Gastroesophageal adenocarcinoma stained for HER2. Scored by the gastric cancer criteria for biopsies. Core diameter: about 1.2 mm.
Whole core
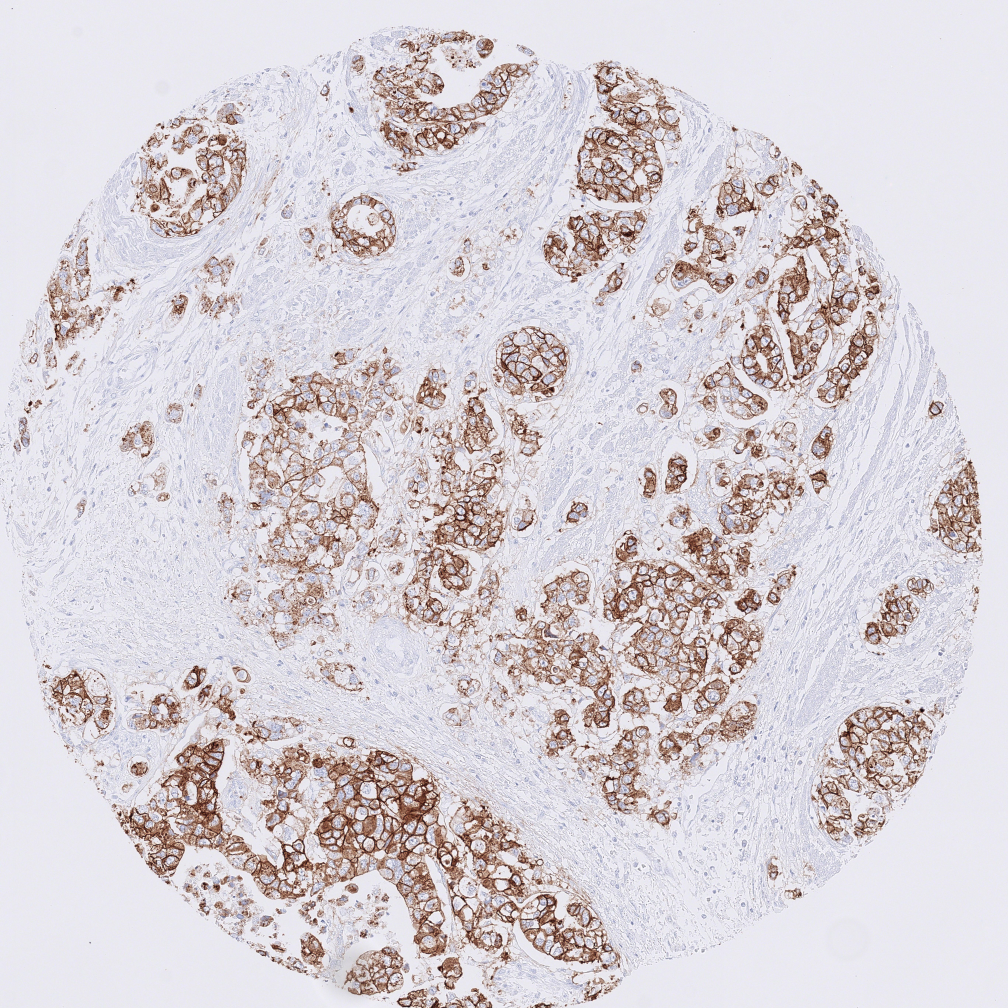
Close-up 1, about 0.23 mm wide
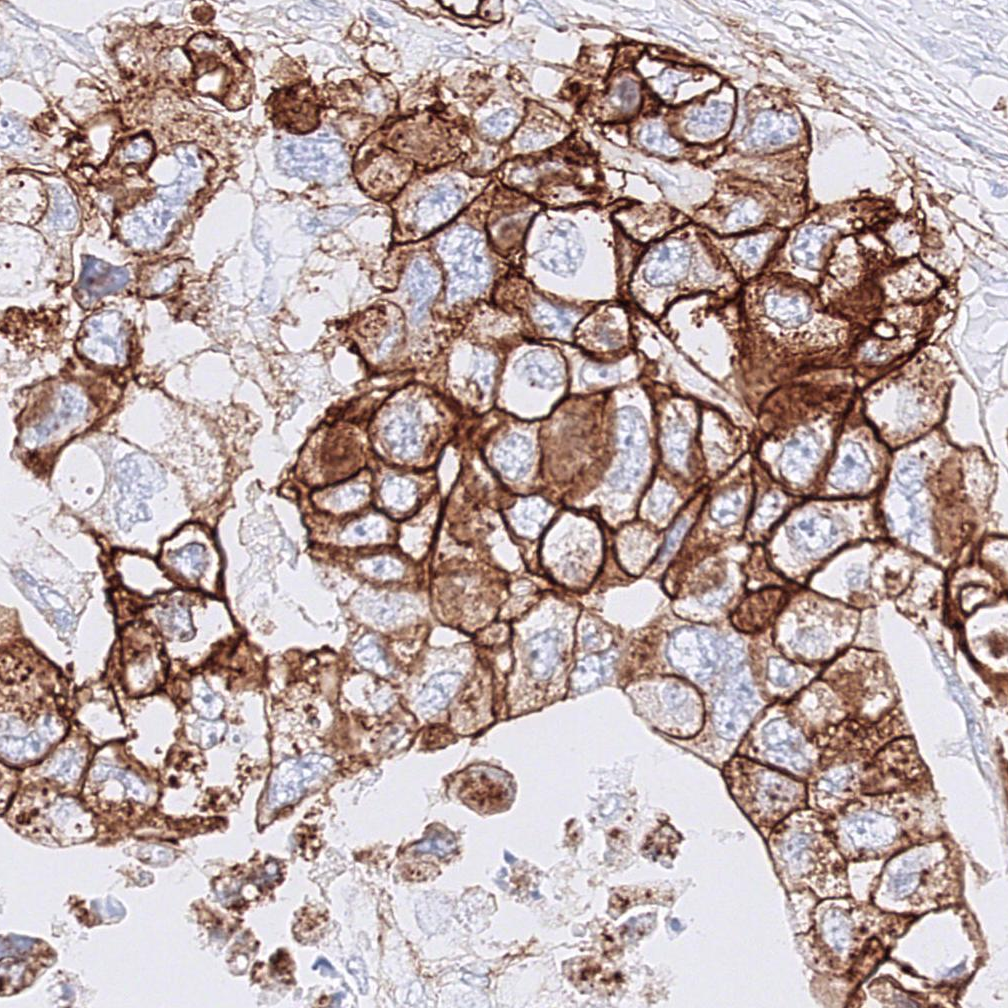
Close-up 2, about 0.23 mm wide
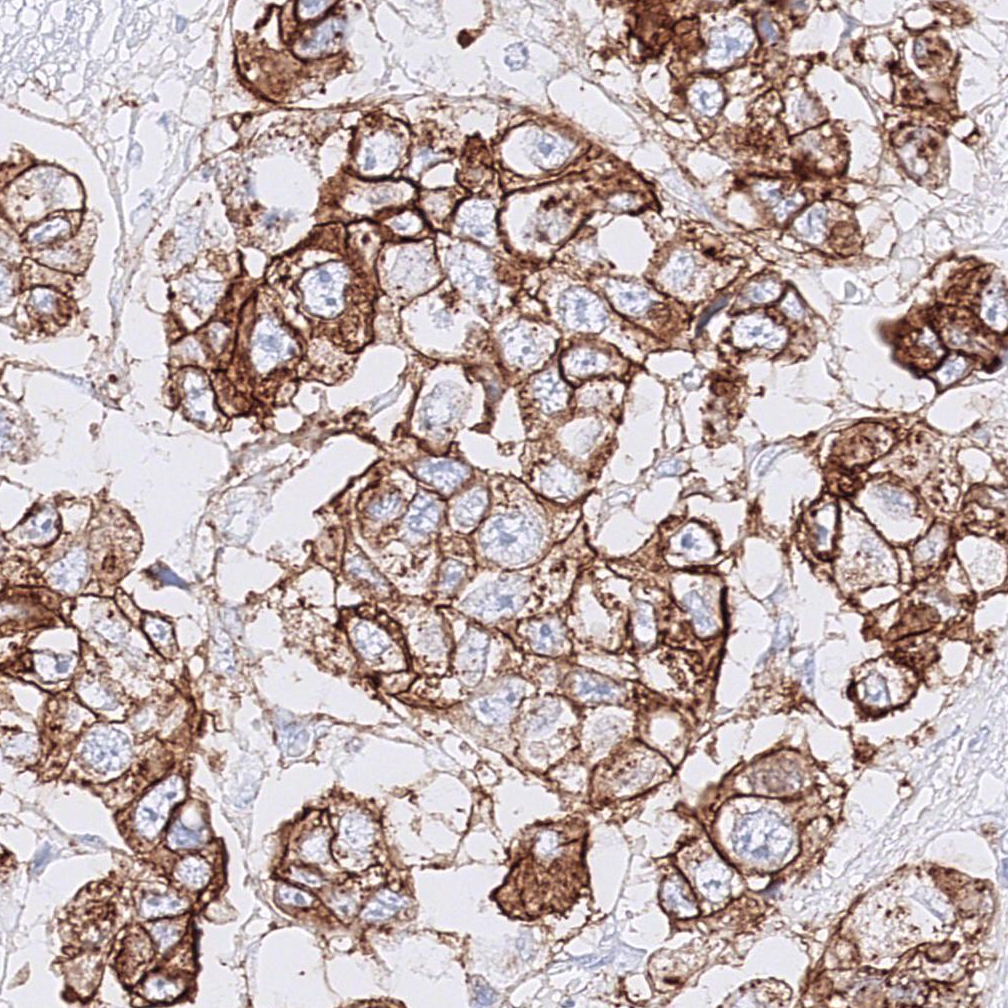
Positive for HER2 by immunohistochemistry (score 3+).